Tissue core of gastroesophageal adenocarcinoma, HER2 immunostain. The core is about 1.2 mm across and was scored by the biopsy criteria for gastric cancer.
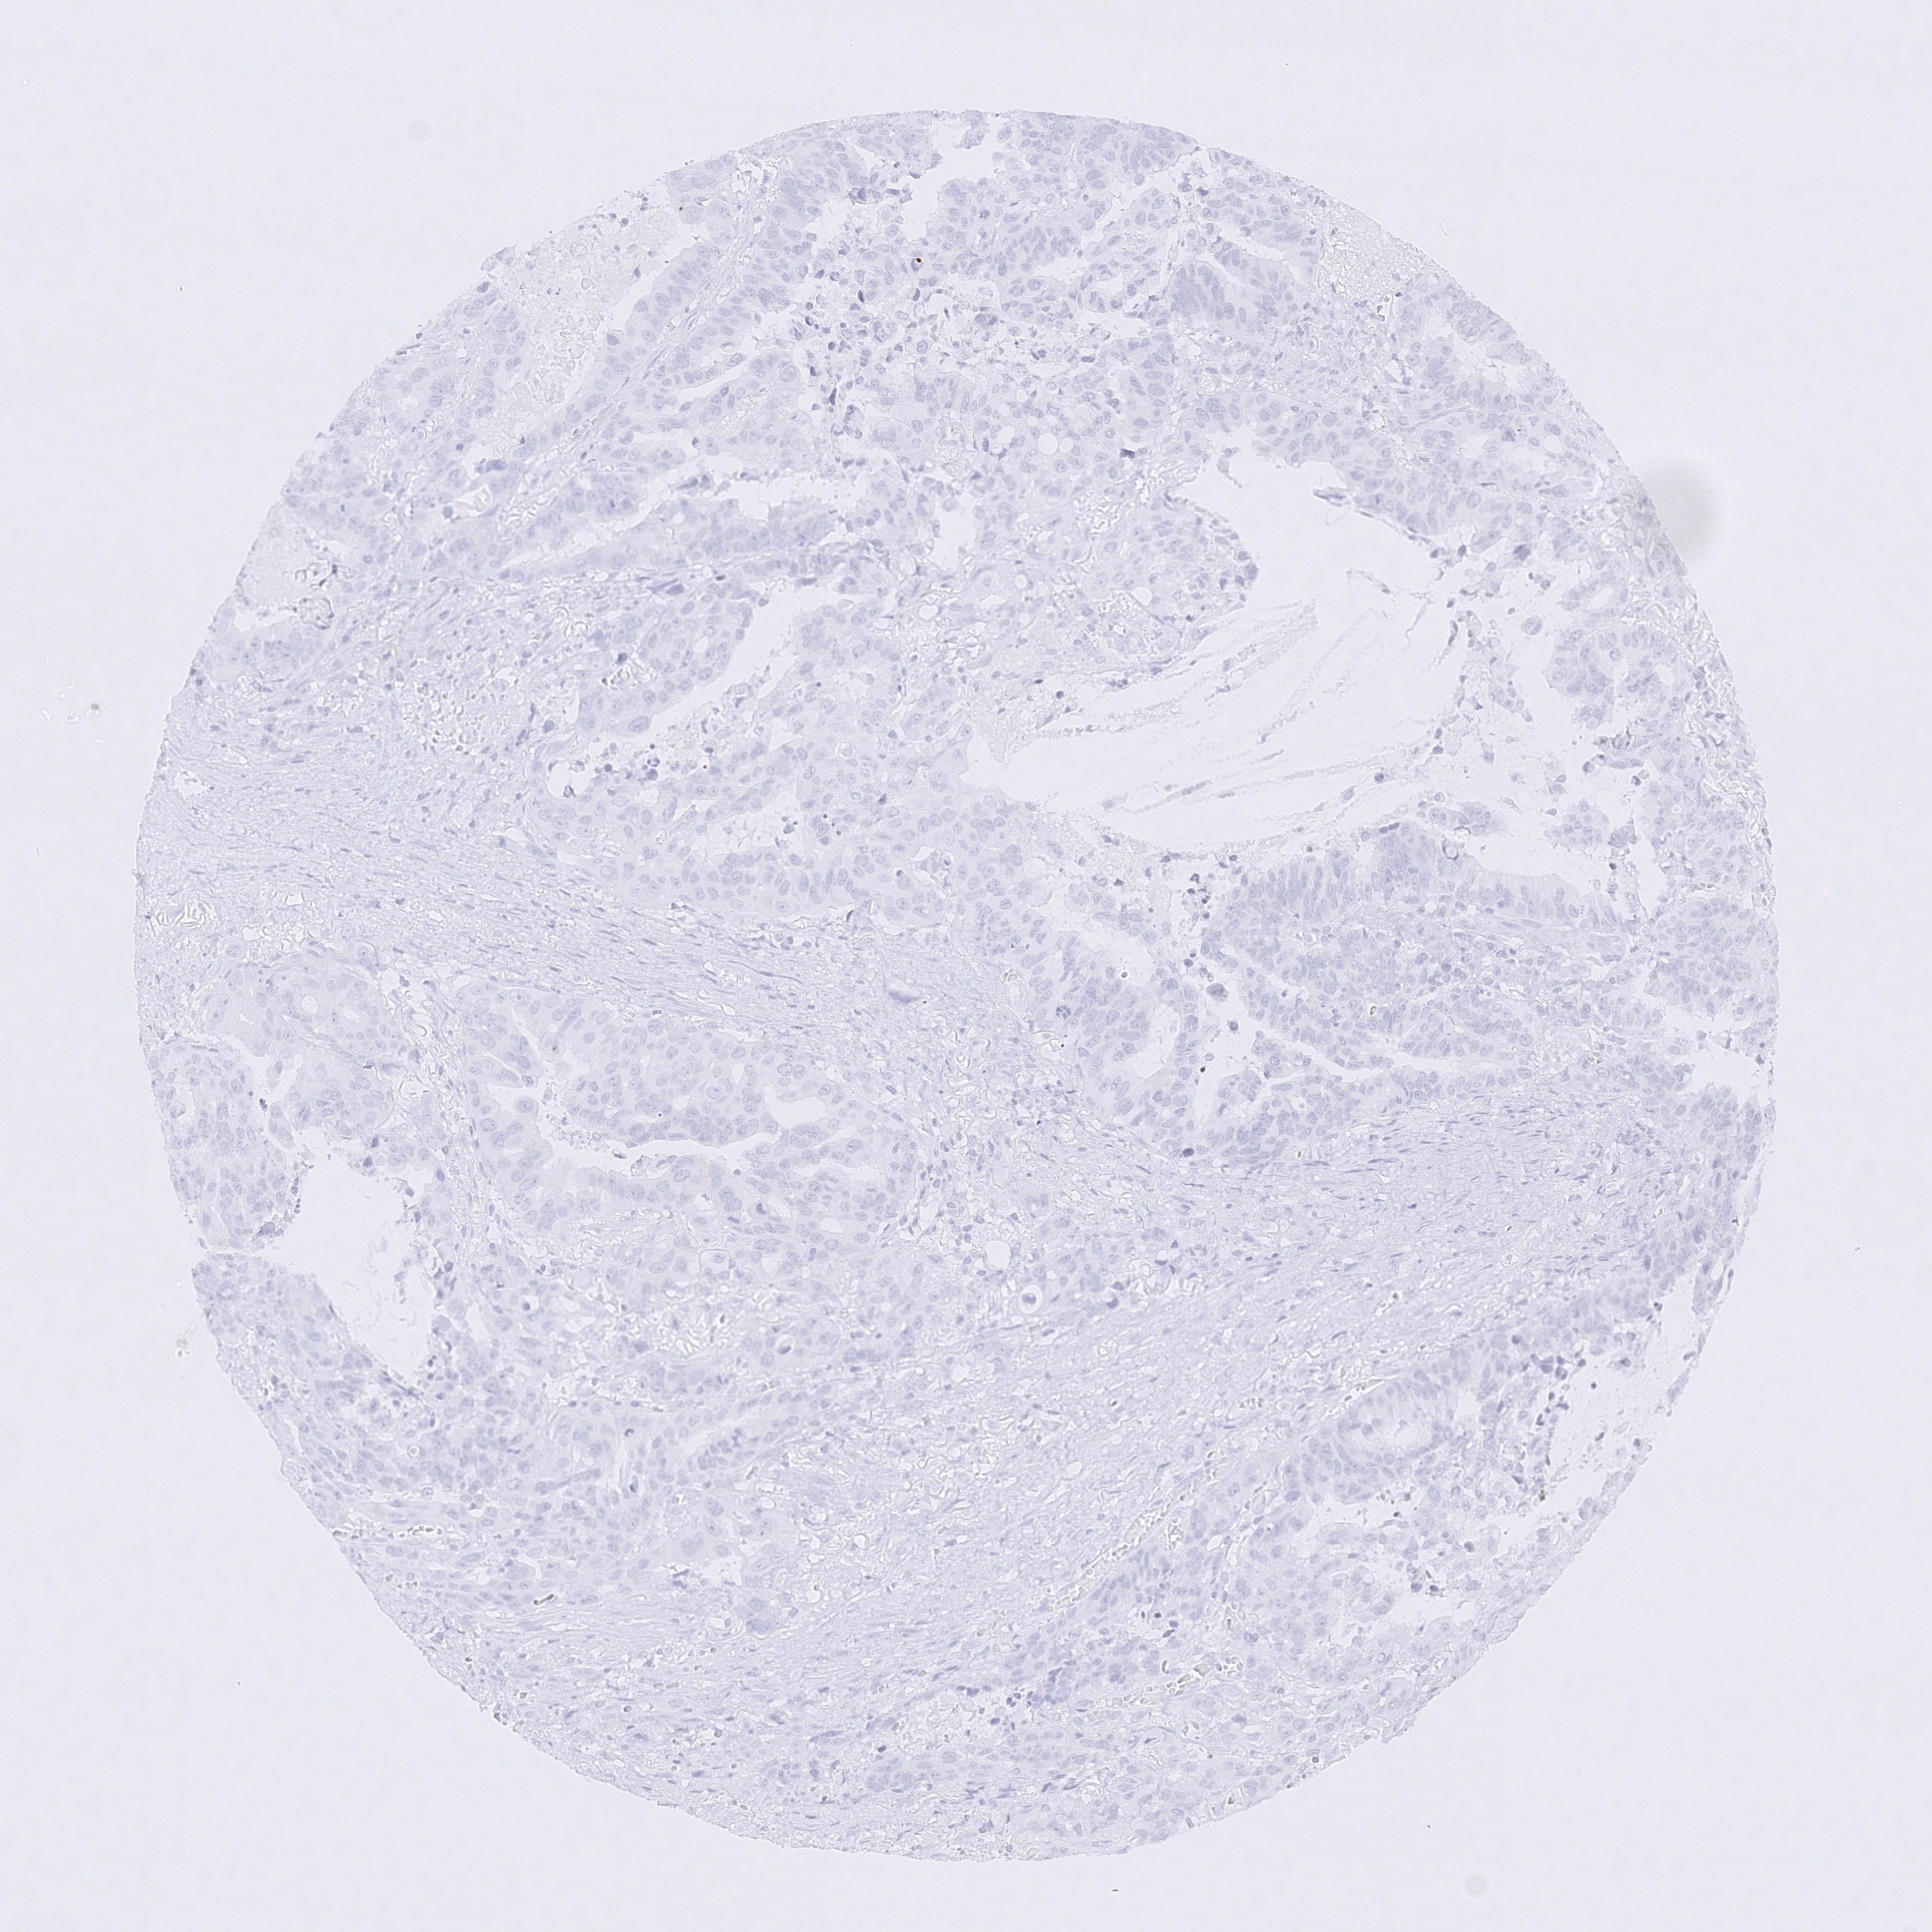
HER2 IHC score: 0
Interpretation: negative